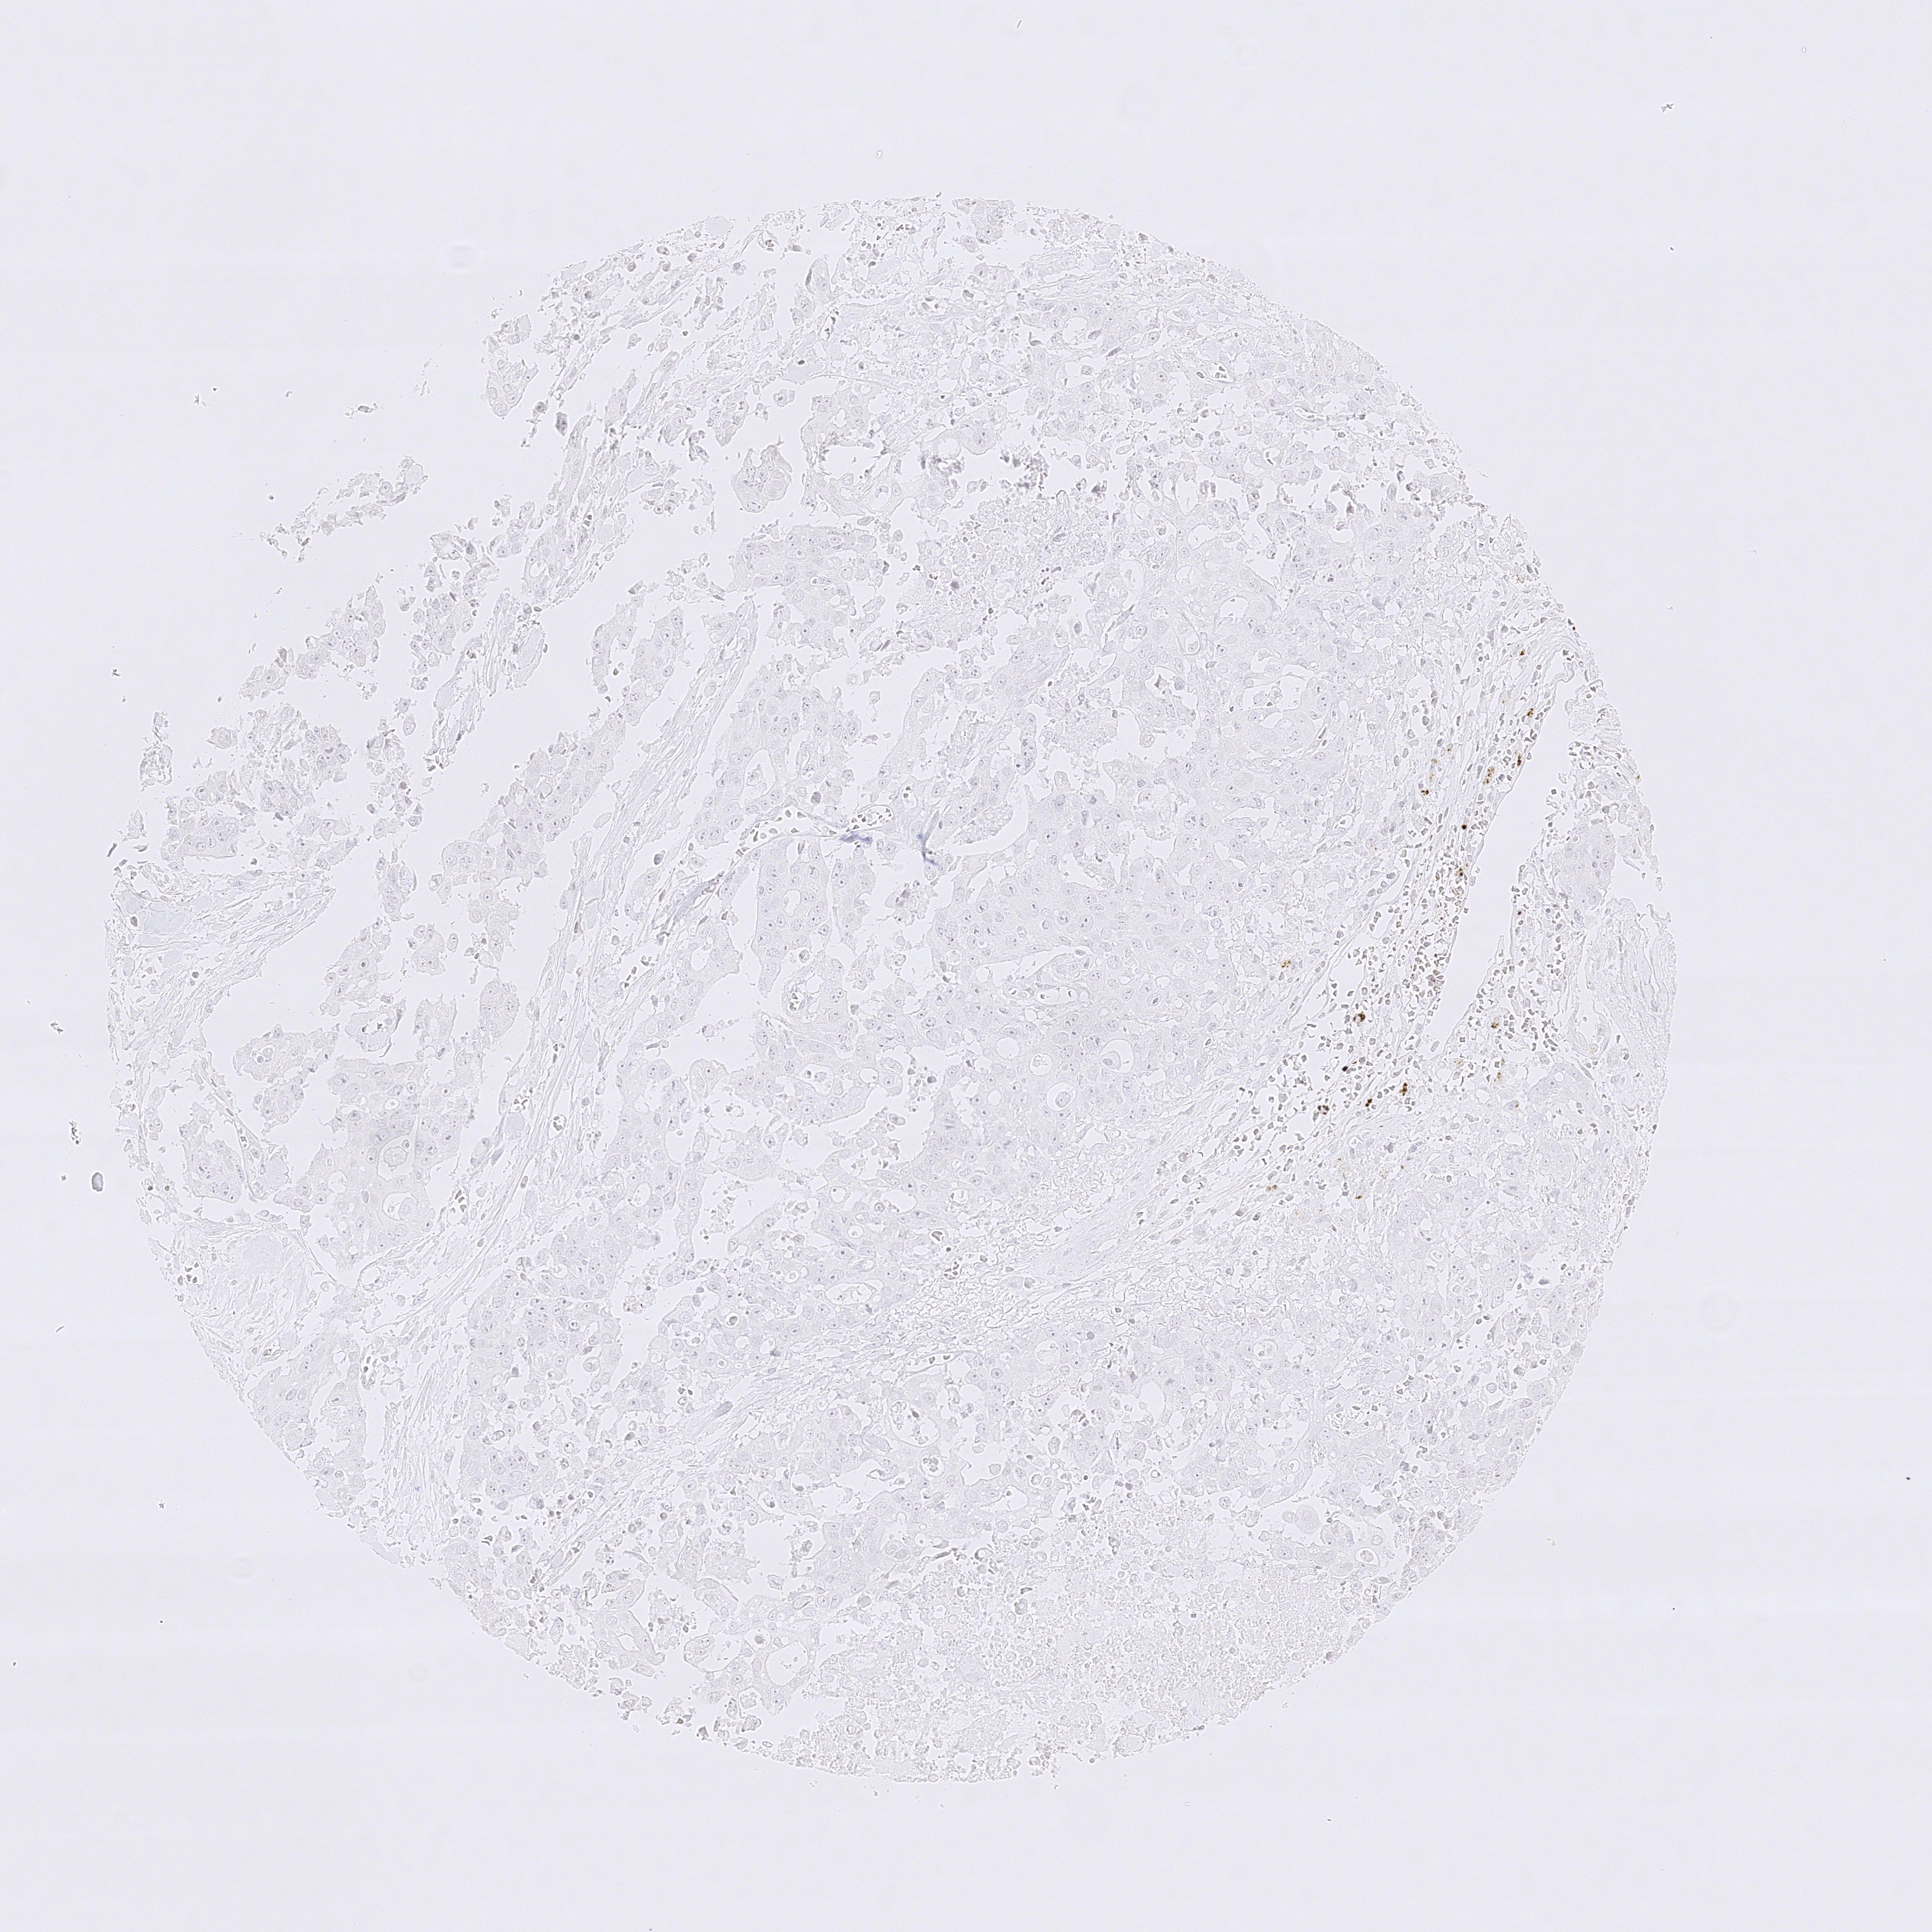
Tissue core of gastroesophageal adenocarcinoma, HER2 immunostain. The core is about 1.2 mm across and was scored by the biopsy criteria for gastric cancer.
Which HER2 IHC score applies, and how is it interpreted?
Score 0, which is negative.